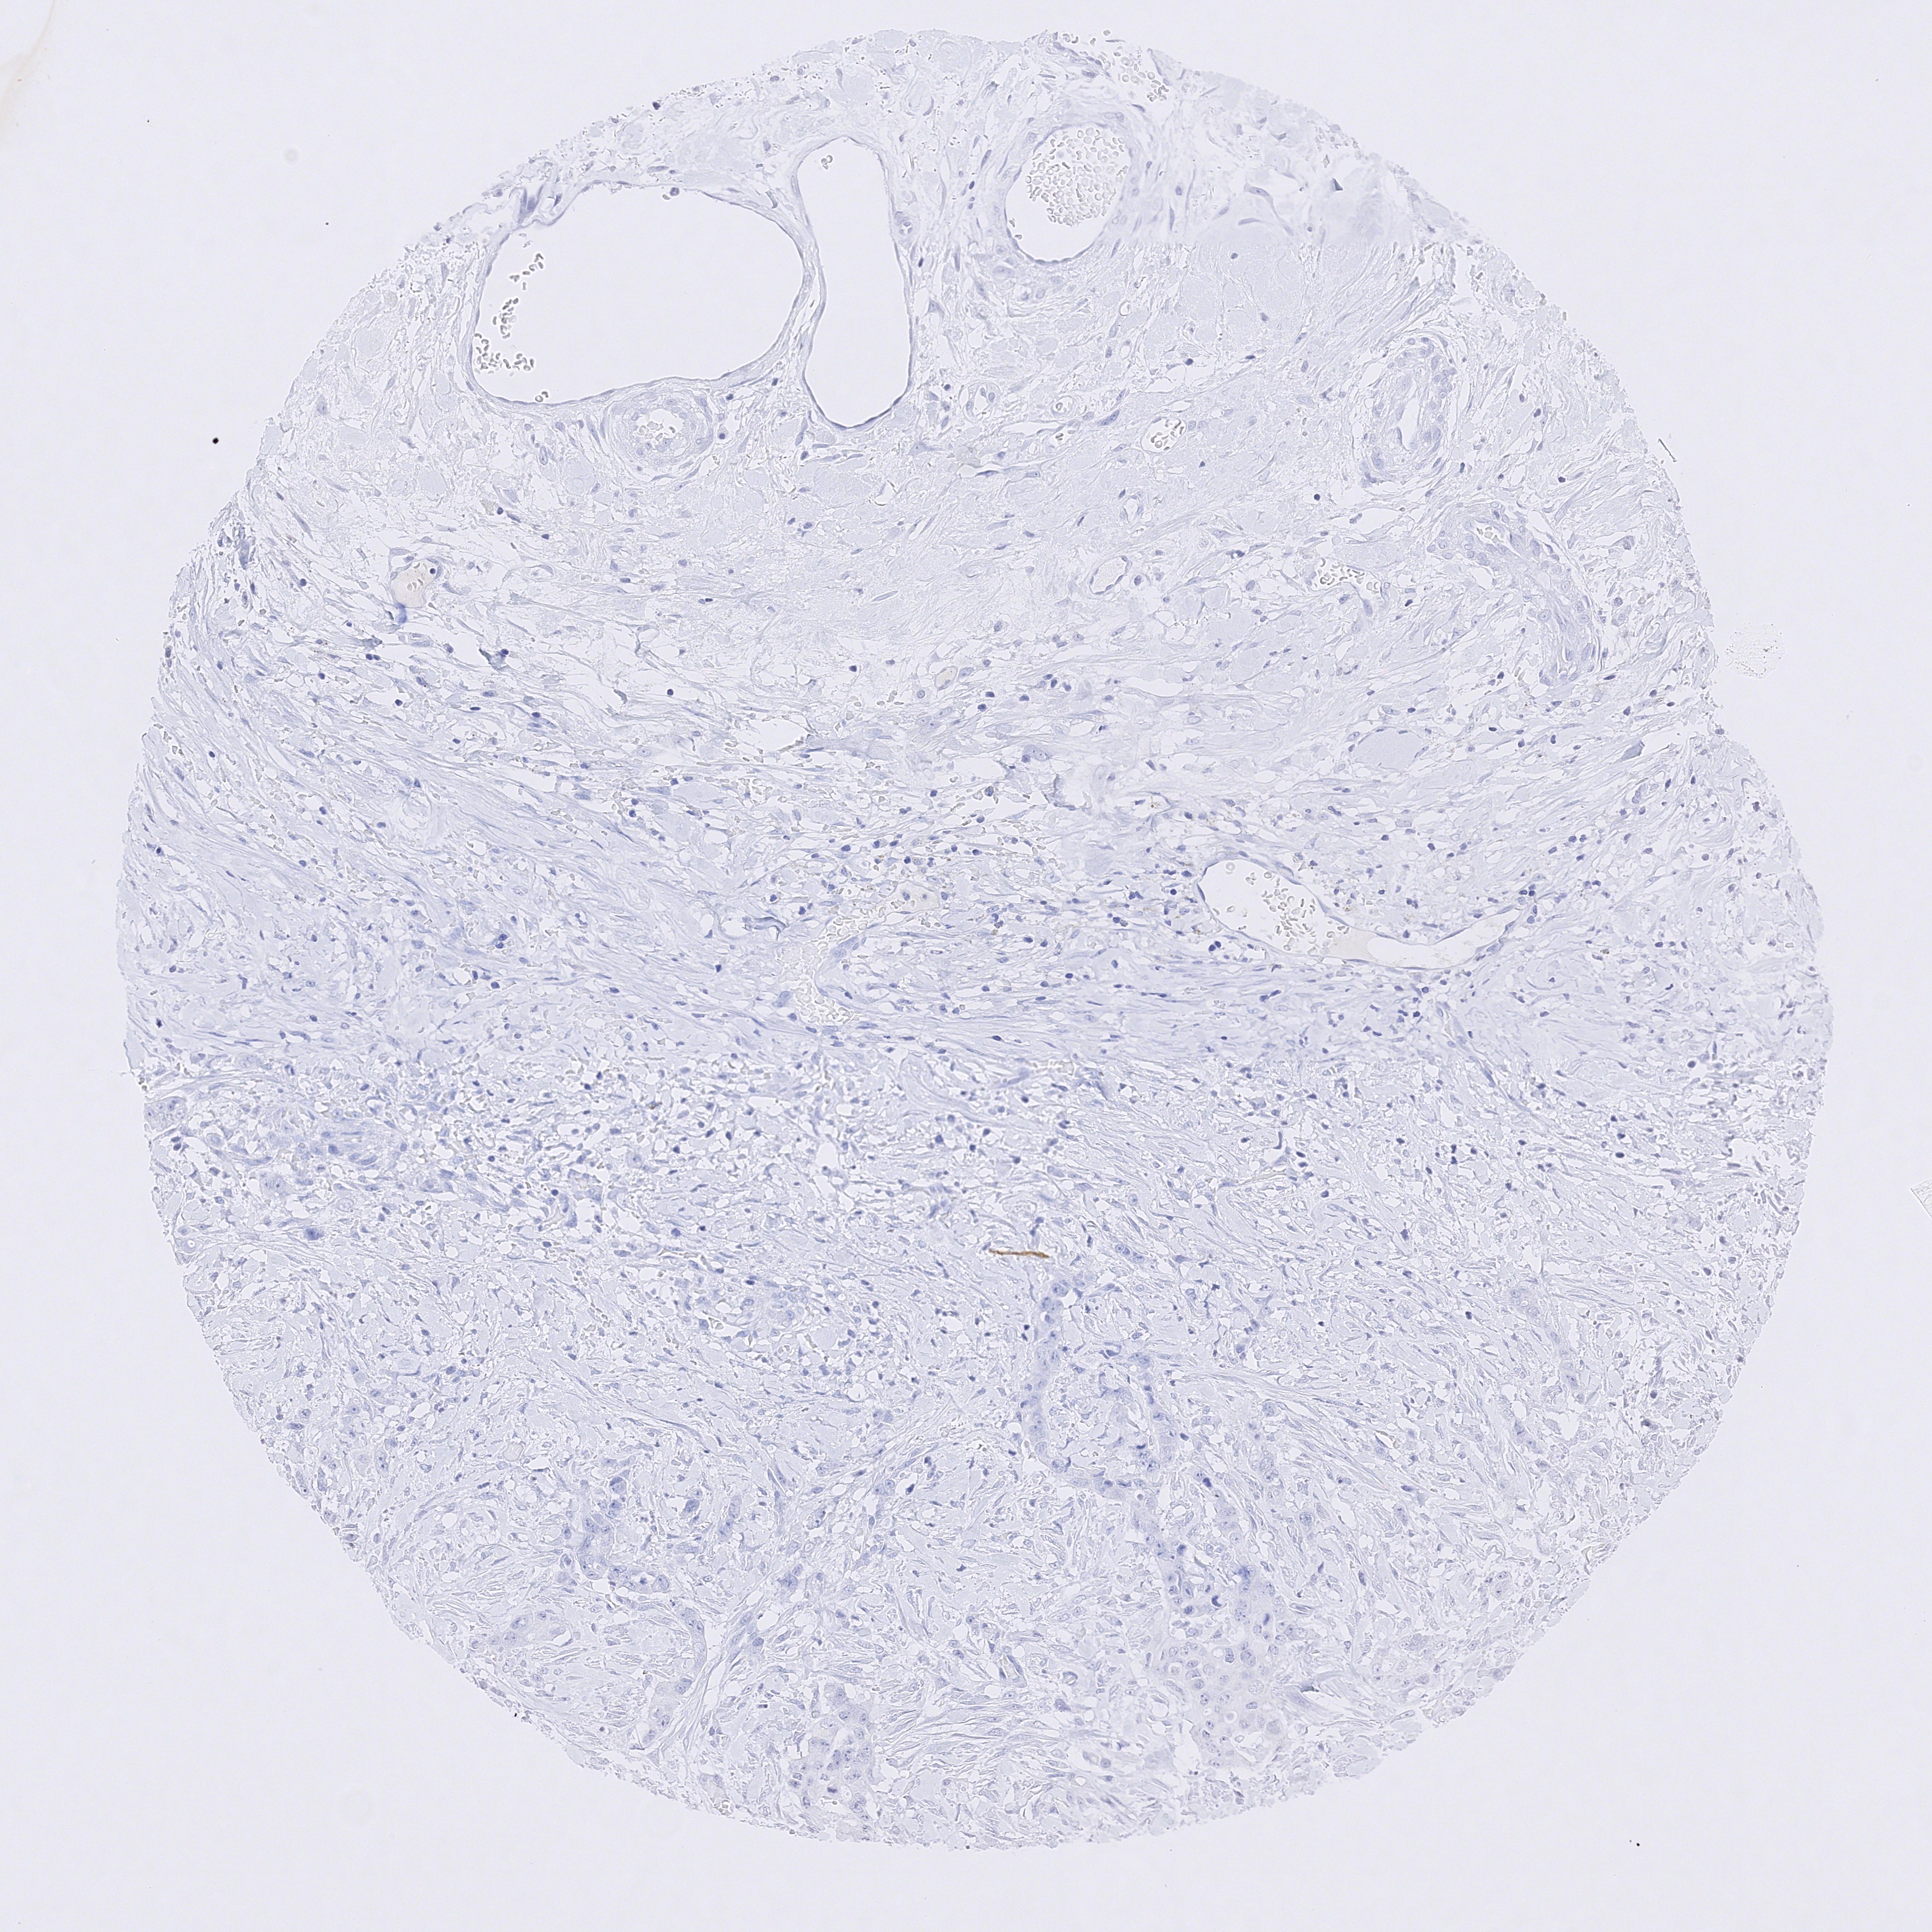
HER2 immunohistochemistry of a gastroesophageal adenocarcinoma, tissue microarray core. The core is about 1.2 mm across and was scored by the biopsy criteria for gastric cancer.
HER2 score: 0 (negative).